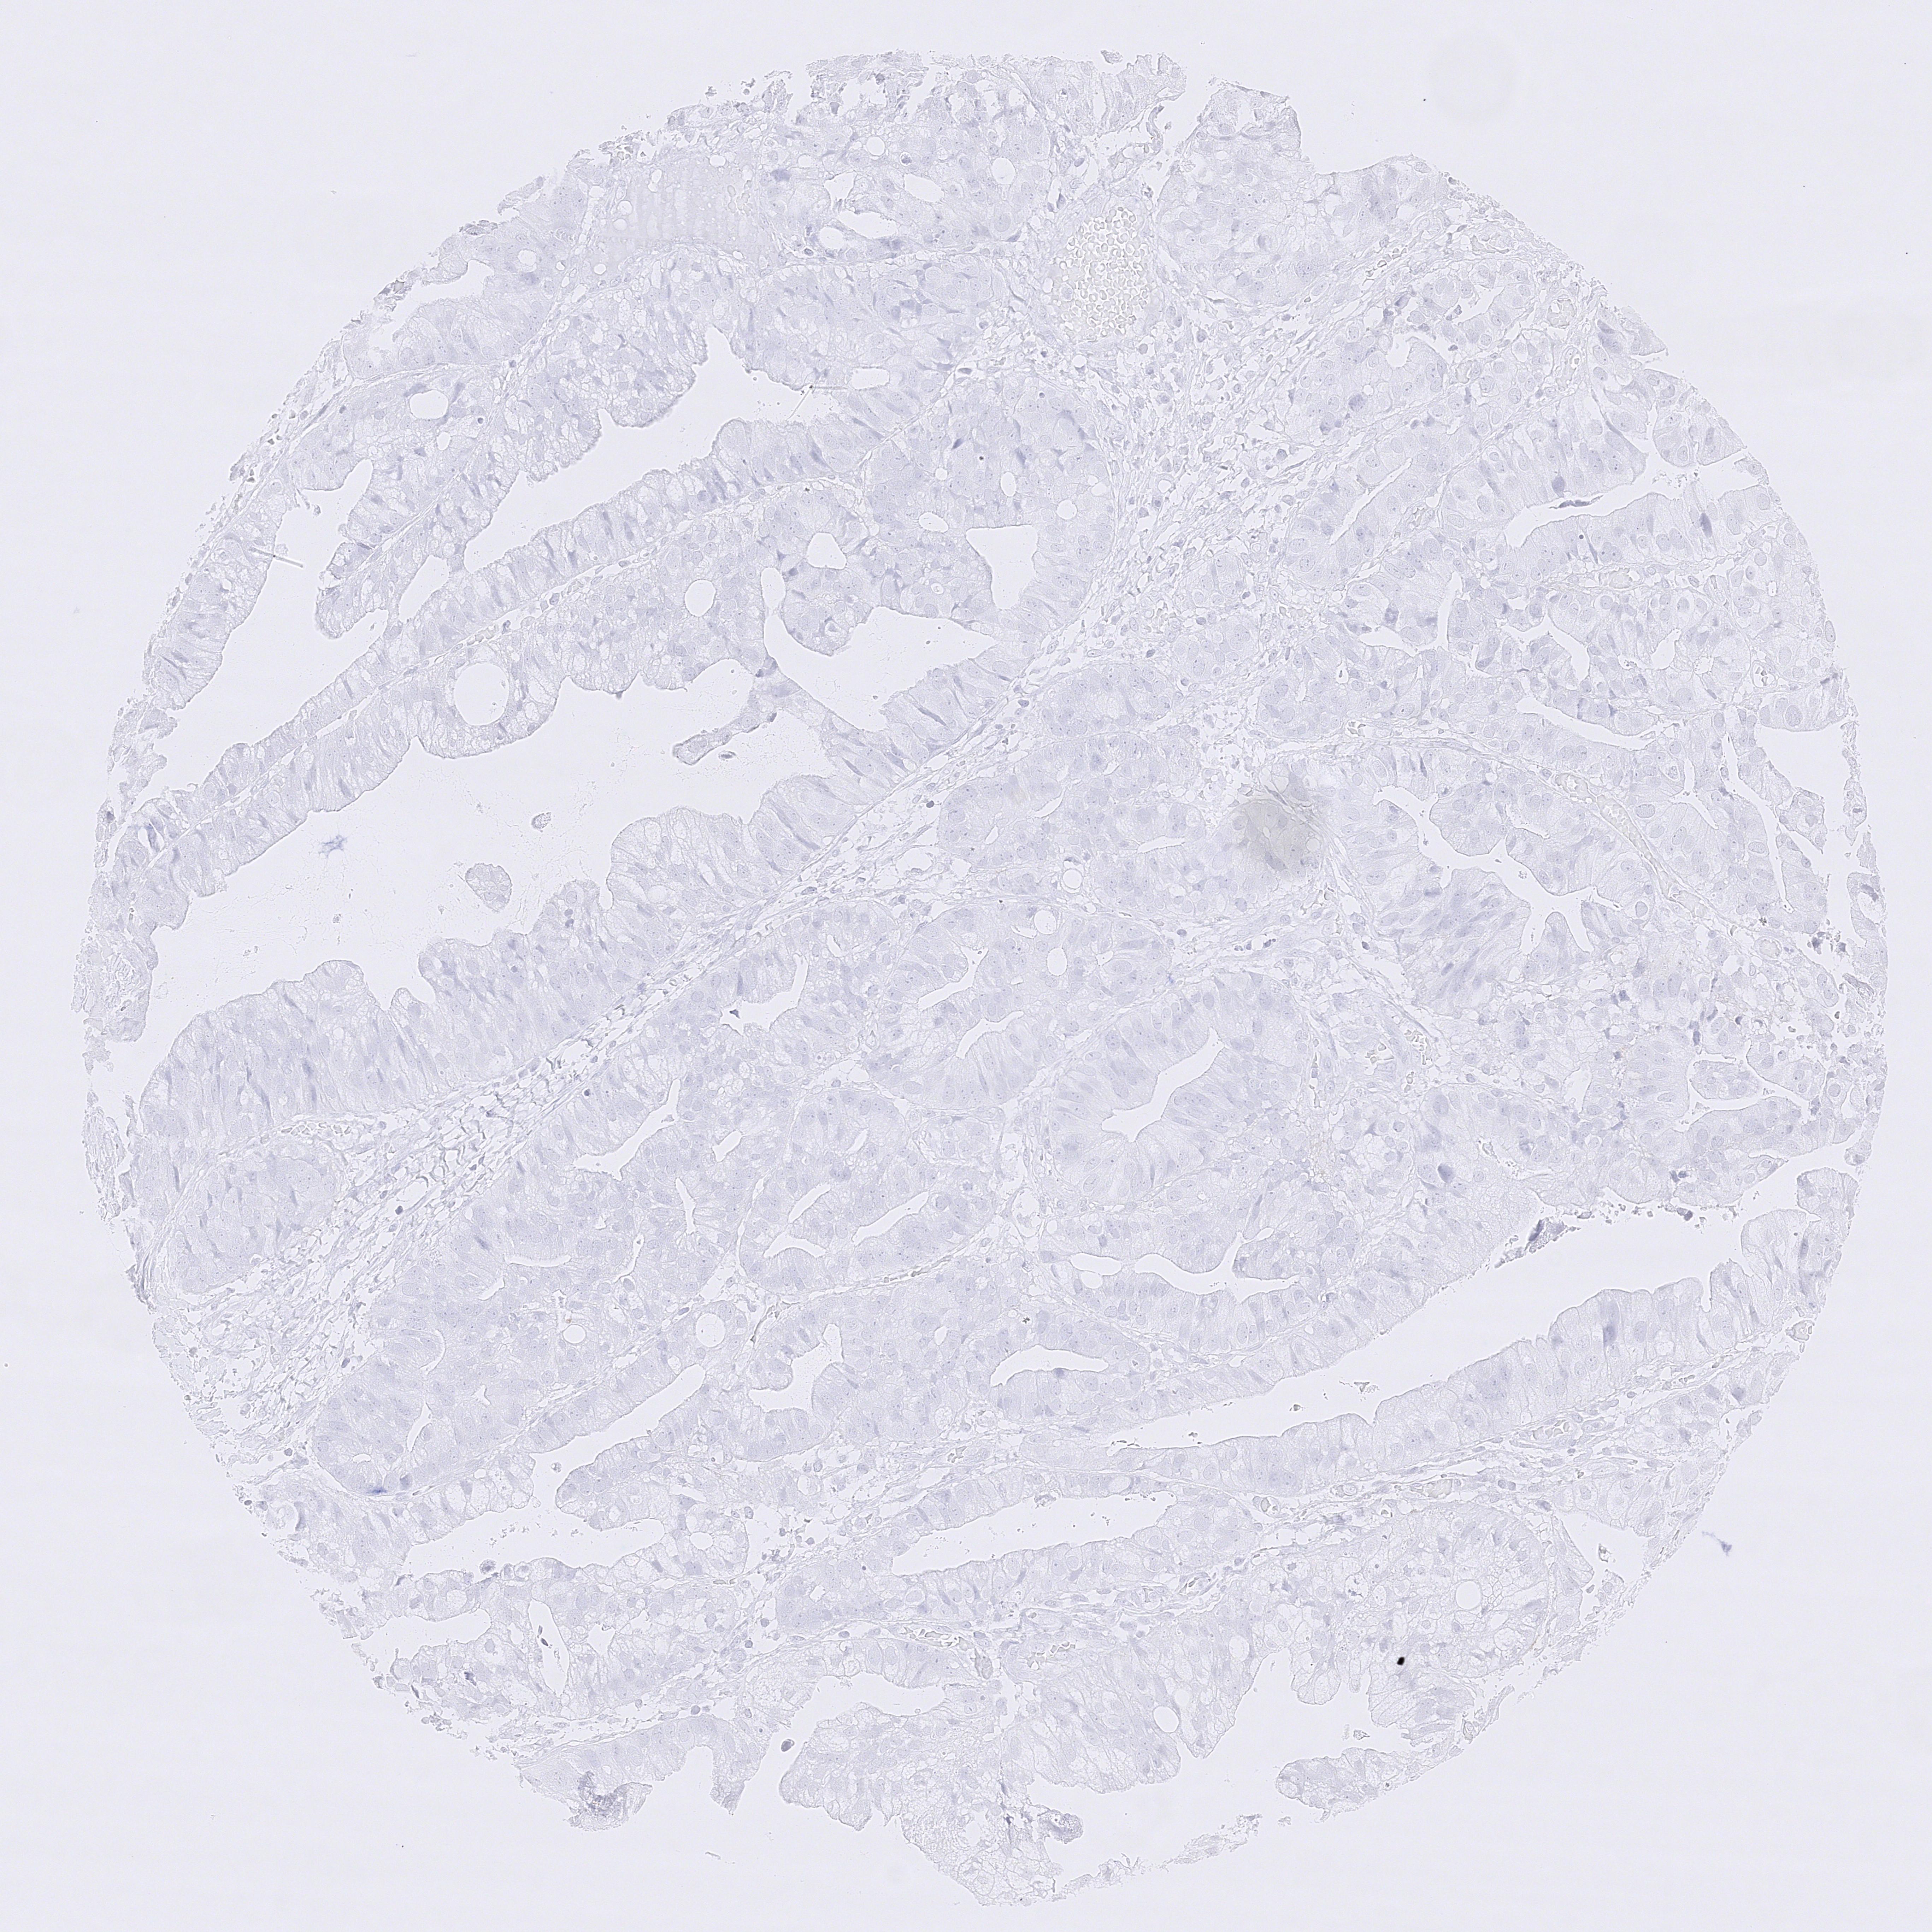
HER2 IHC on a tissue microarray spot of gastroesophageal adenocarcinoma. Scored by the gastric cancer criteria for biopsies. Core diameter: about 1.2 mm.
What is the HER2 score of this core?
HER2 IHC score: 0 (negative).